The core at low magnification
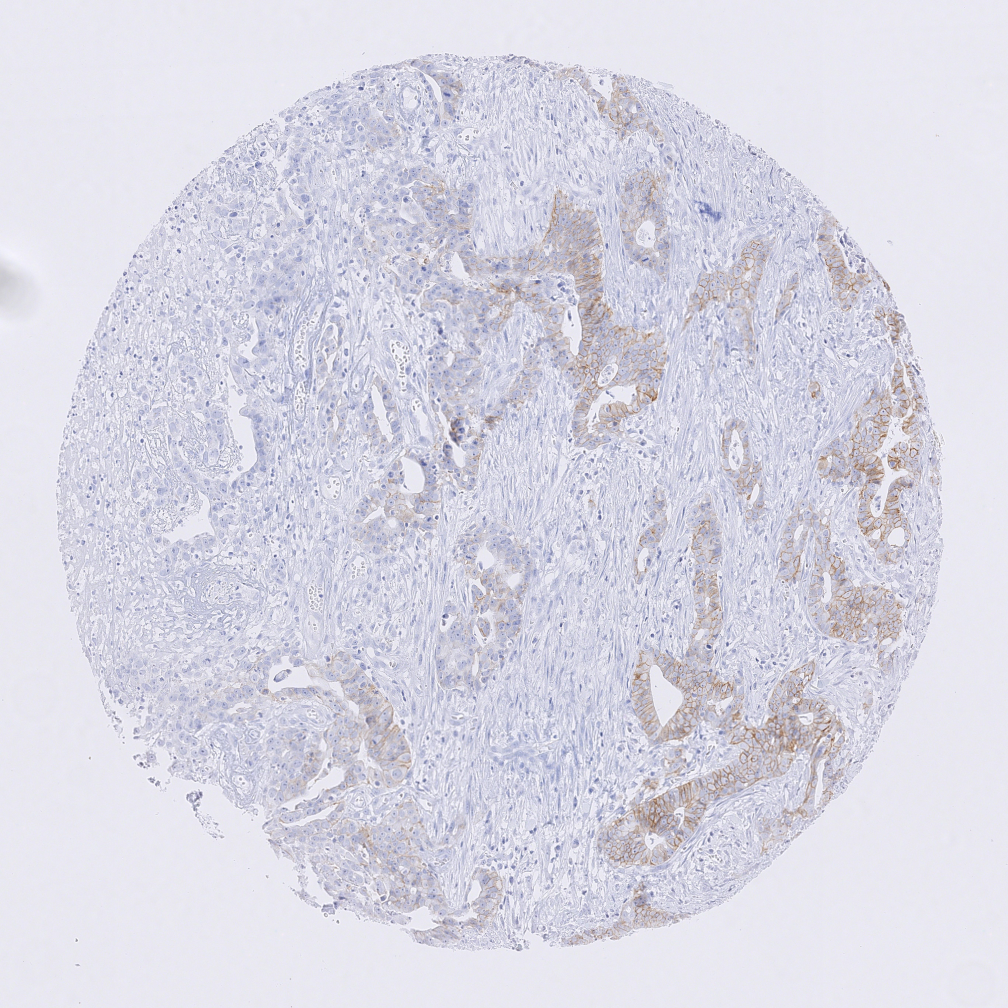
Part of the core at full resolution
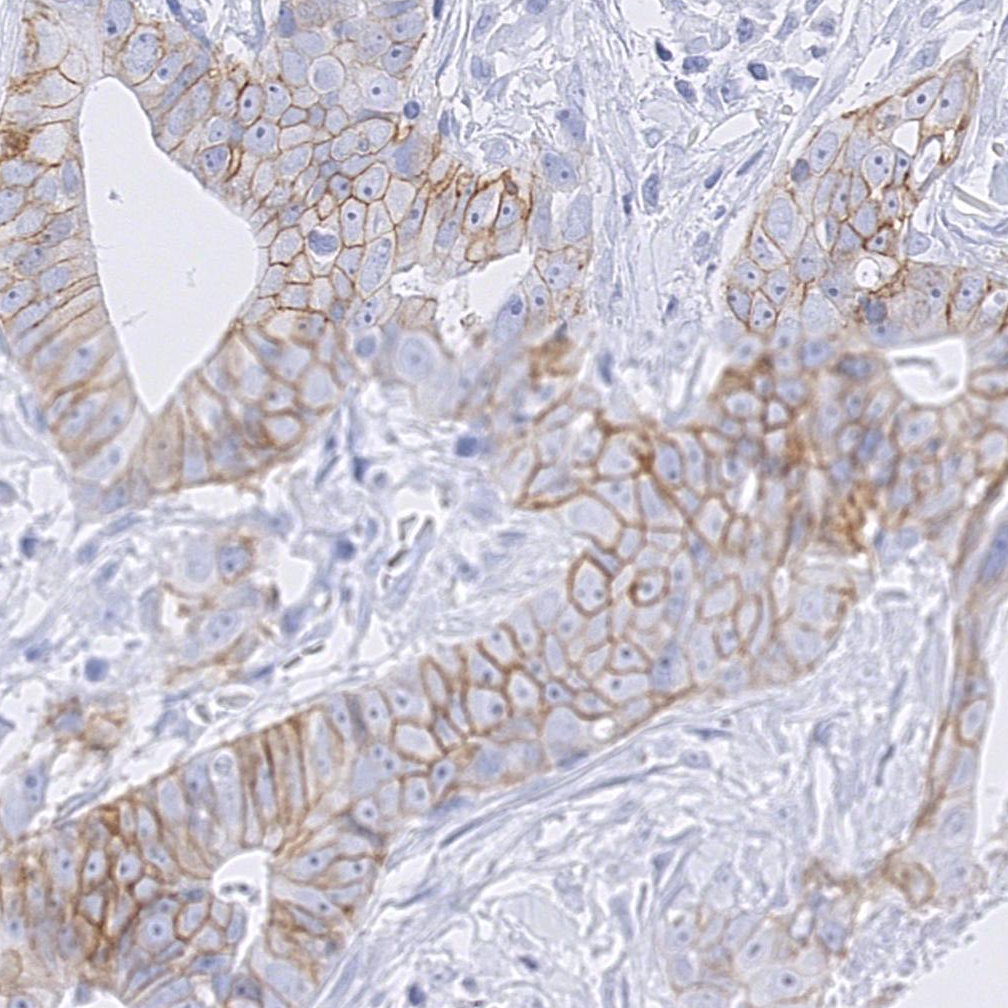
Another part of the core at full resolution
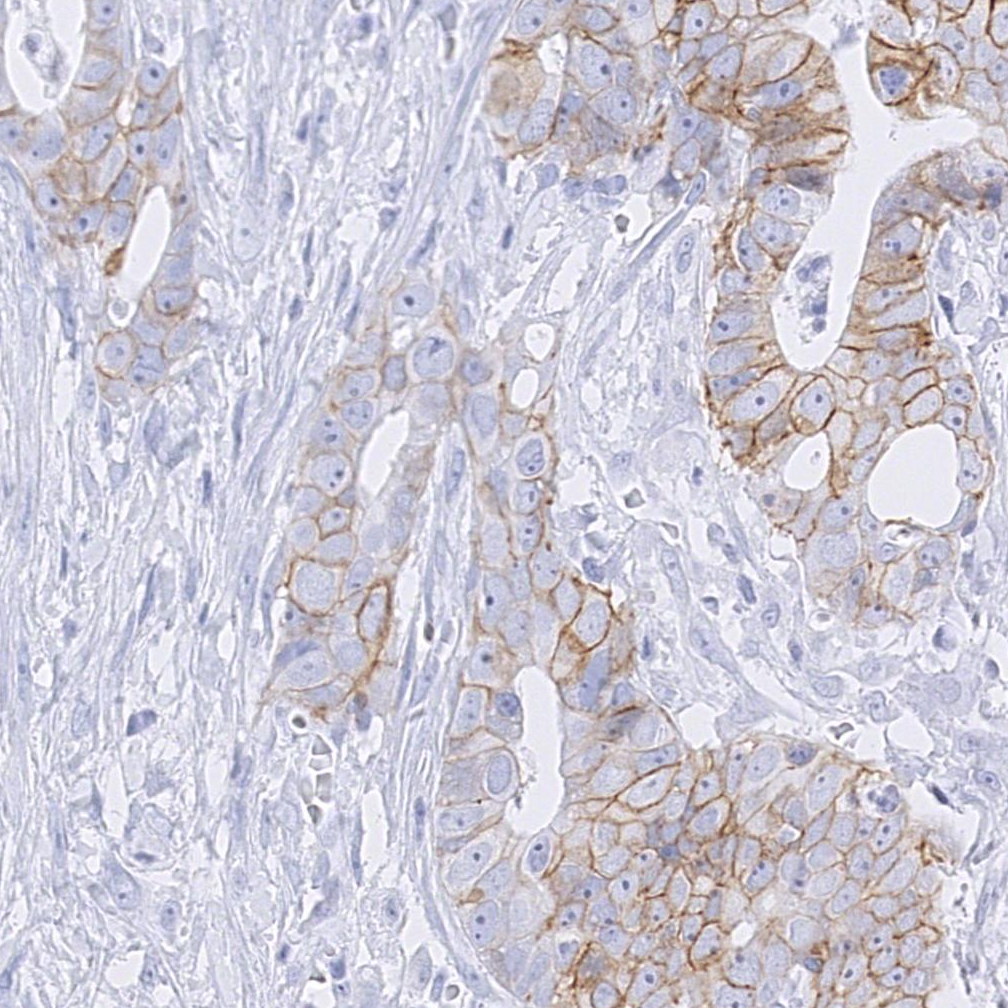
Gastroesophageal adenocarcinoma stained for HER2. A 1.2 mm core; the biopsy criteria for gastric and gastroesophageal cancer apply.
{"her2_score": "2+", "interpretation": "equivocal"}
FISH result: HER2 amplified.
Final HER2 status: positive.